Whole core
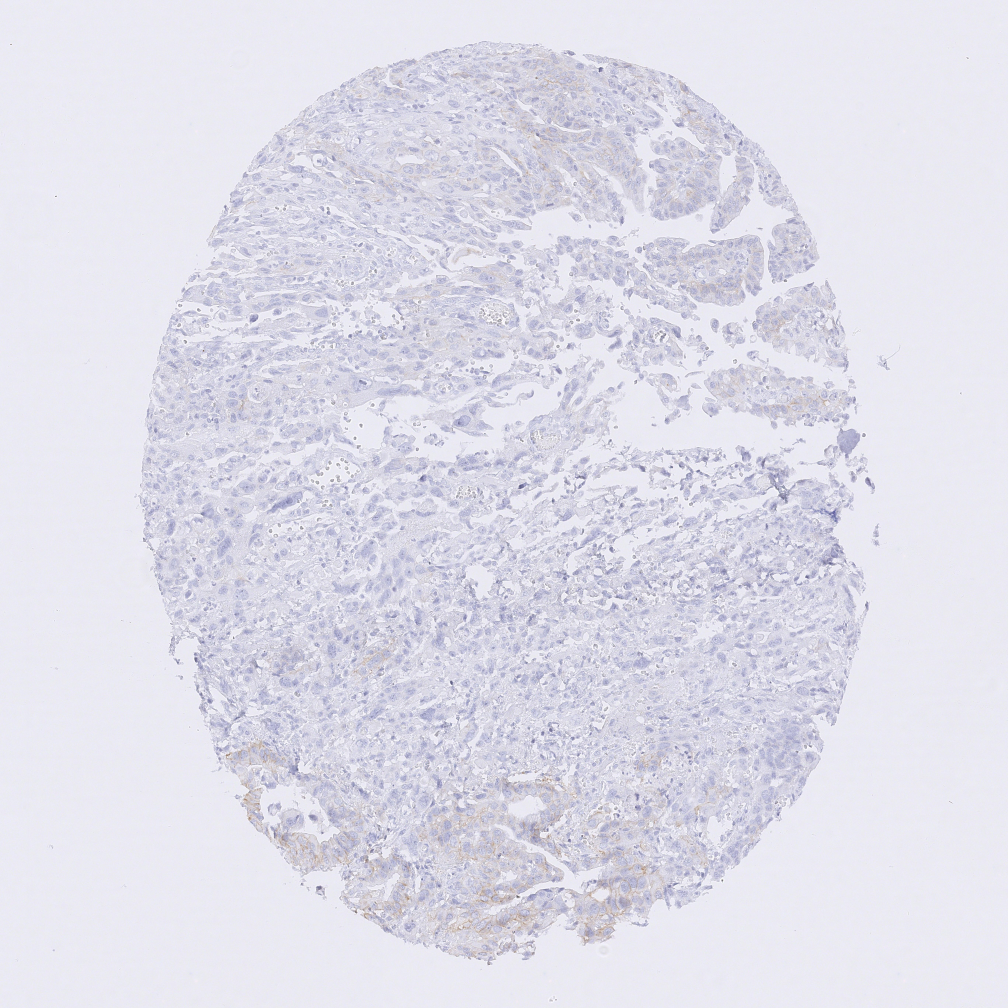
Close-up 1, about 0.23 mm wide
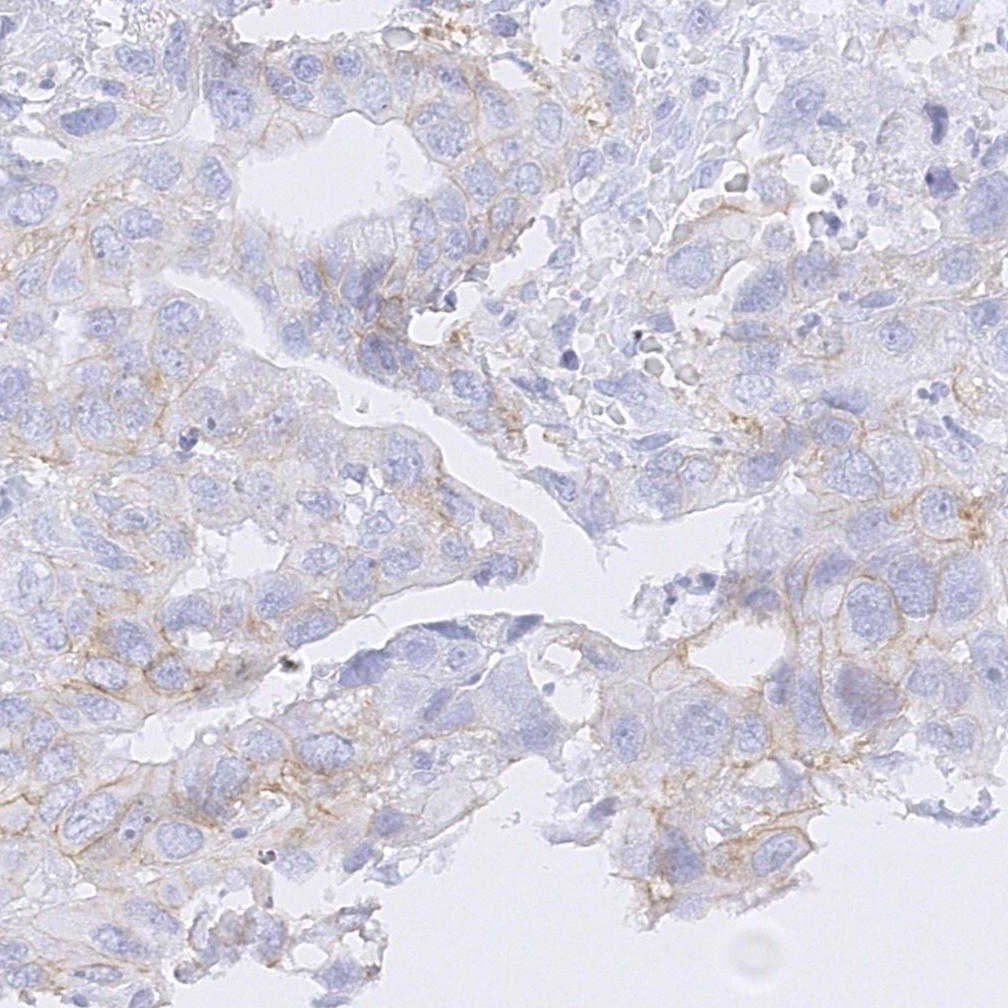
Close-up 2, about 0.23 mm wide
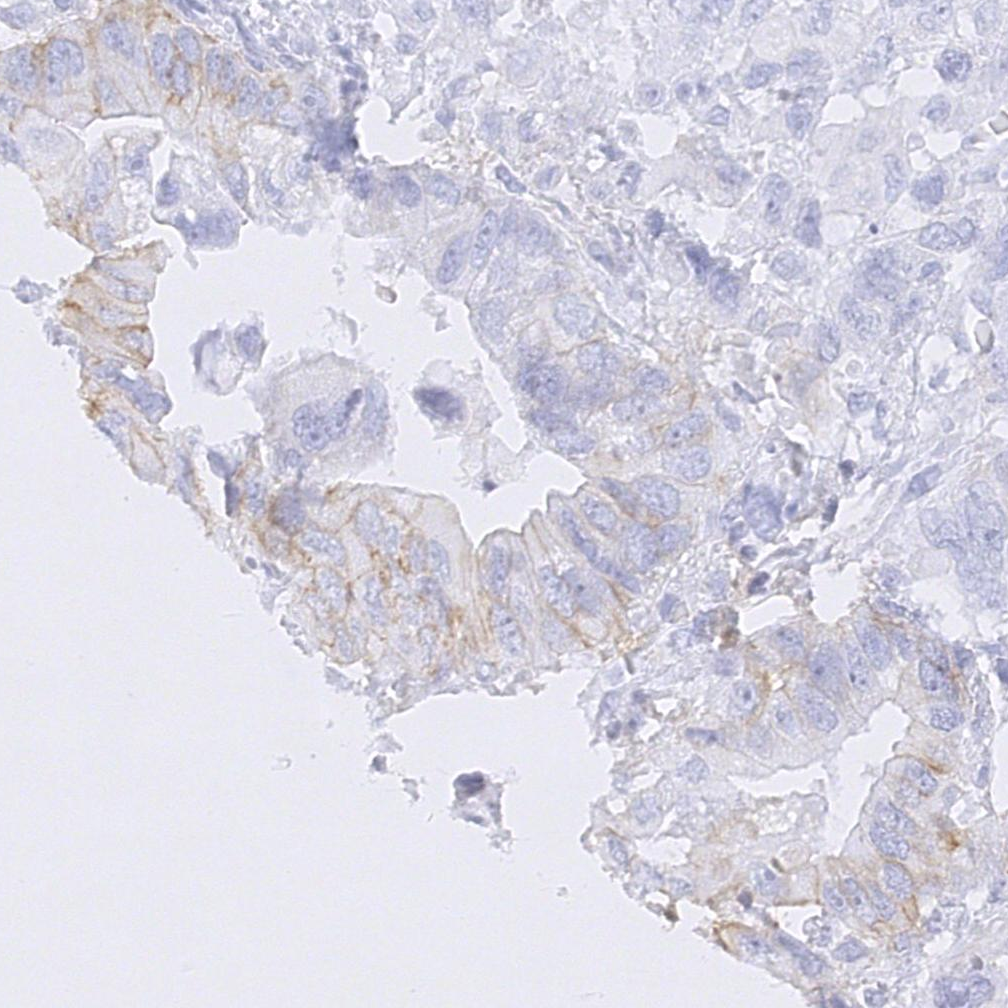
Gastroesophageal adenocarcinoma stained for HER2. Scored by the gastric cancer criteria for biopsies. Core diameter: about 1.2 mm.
HER2 score 0, negative.